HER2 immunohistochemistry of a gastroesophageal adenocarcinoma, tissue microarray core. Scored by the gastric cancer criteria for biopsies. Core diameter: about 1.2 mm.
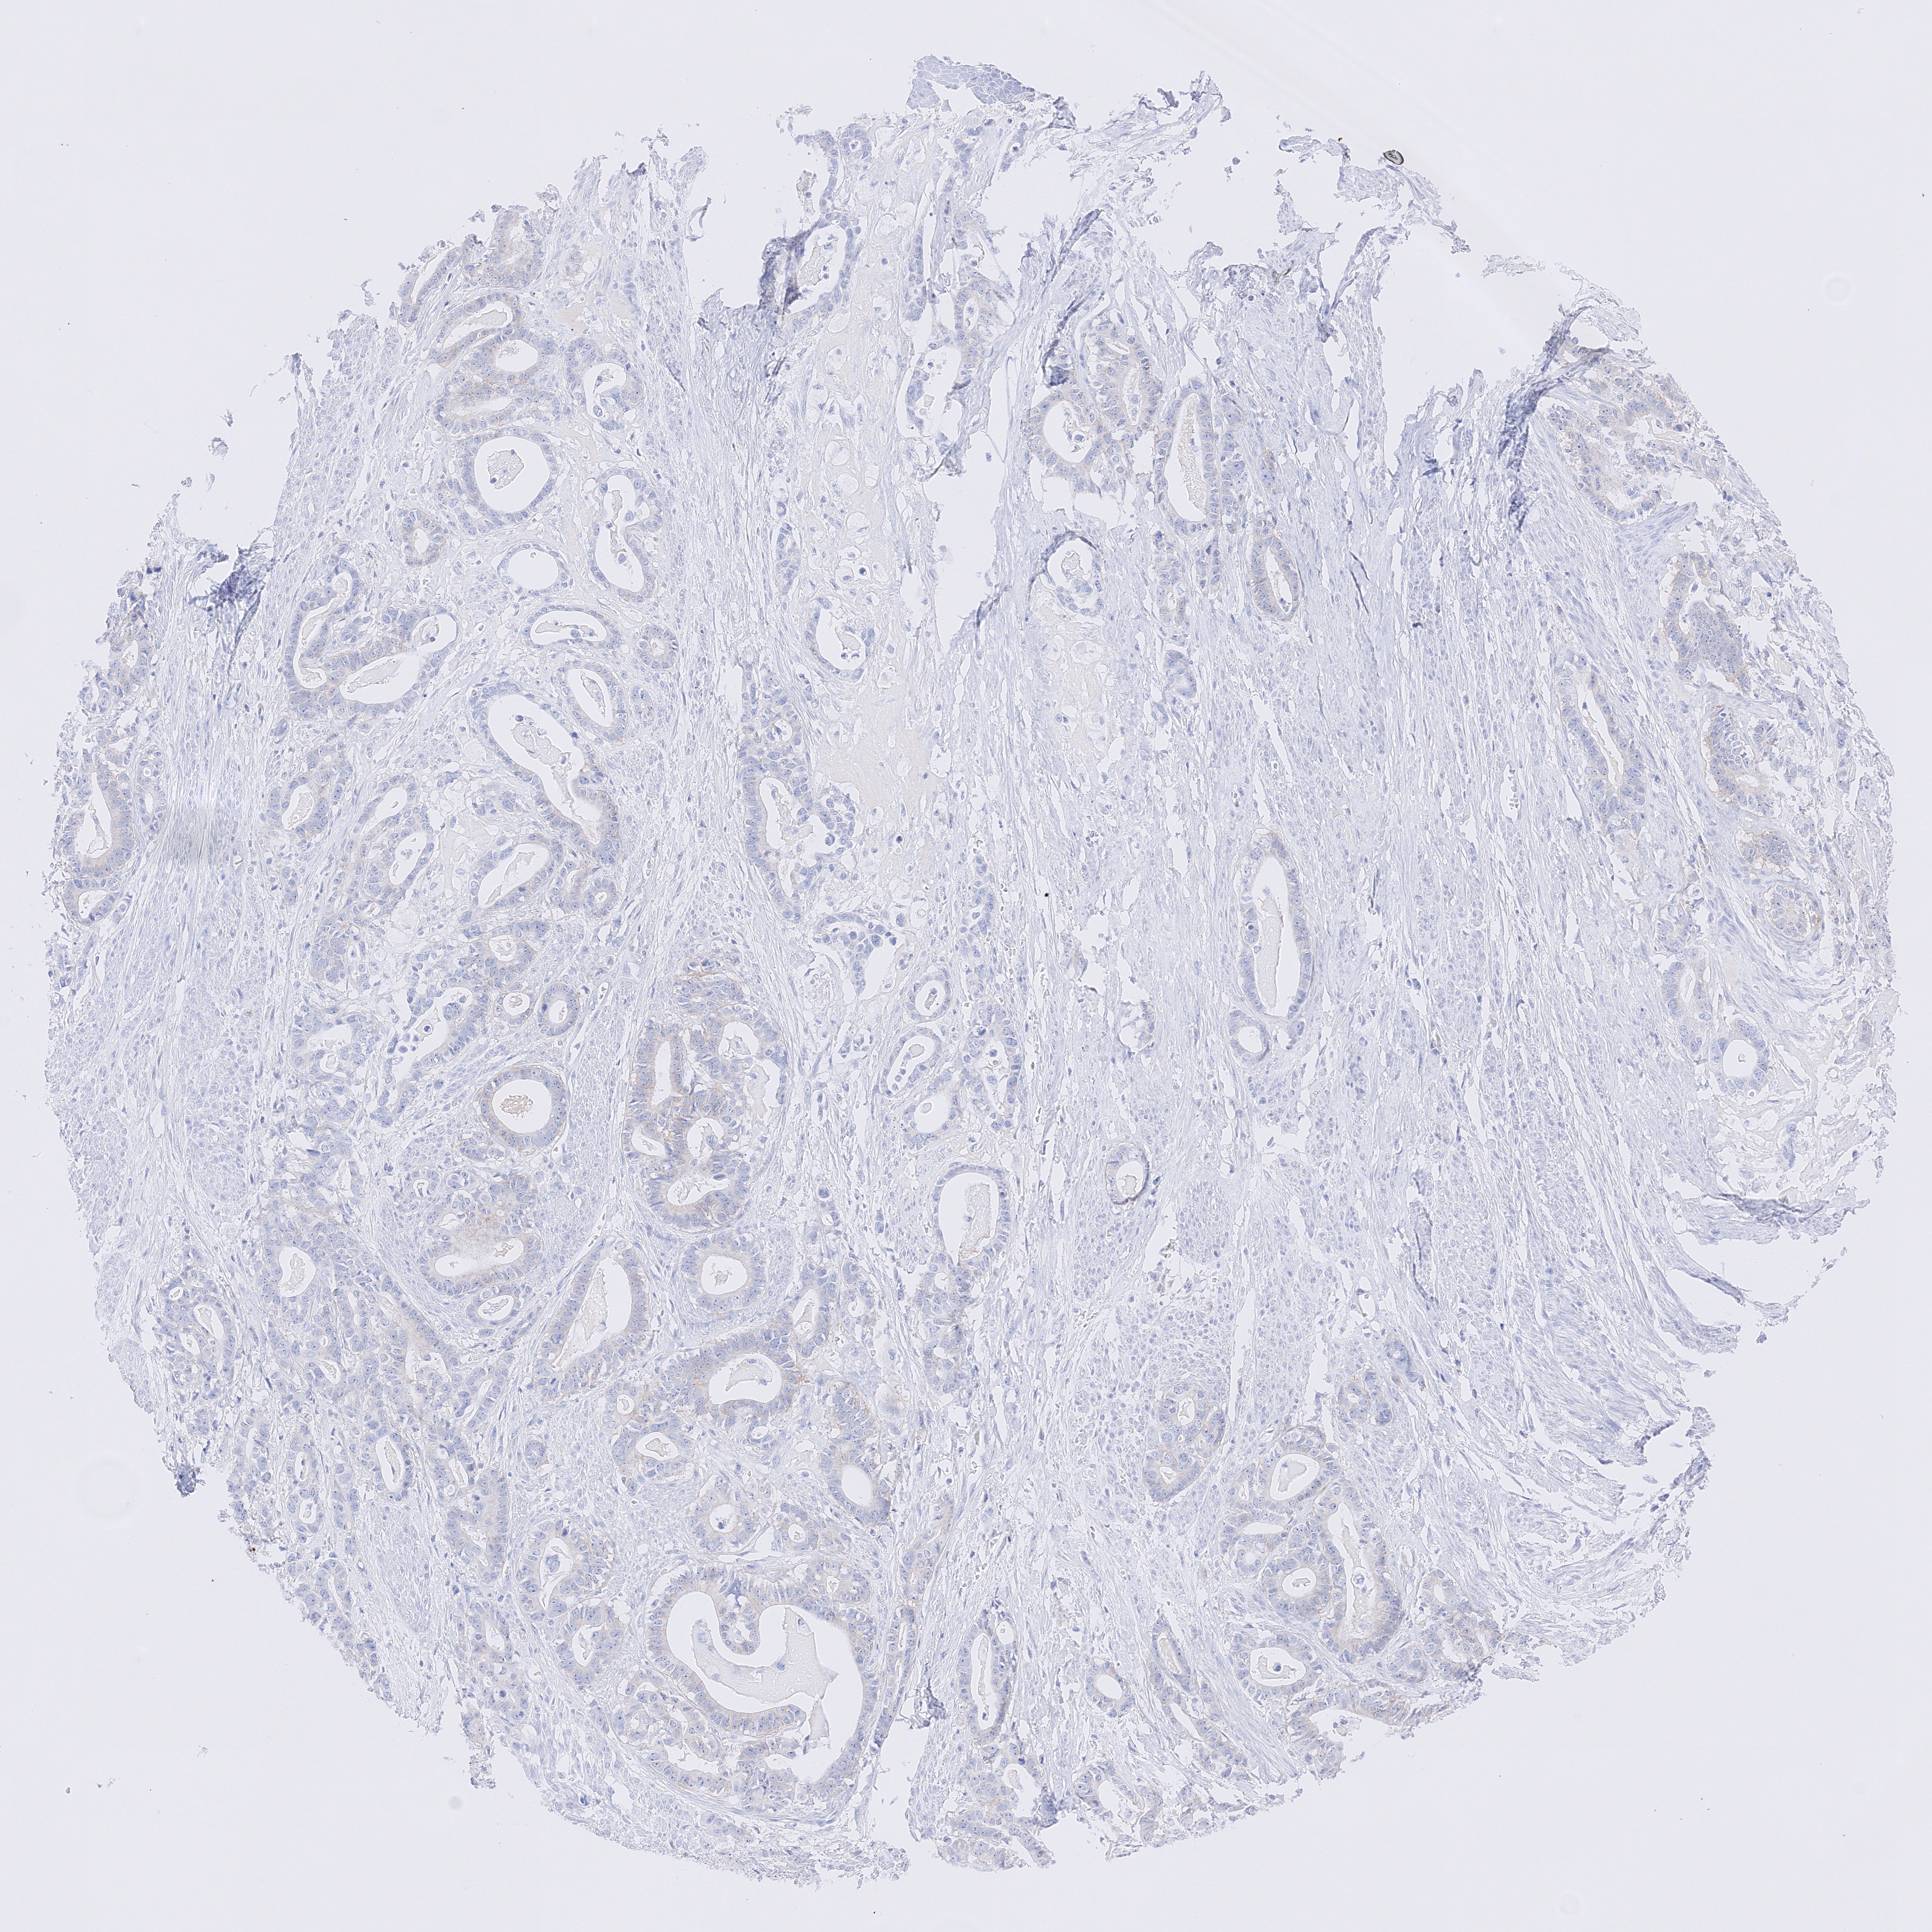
{"her2_status": "negative"}